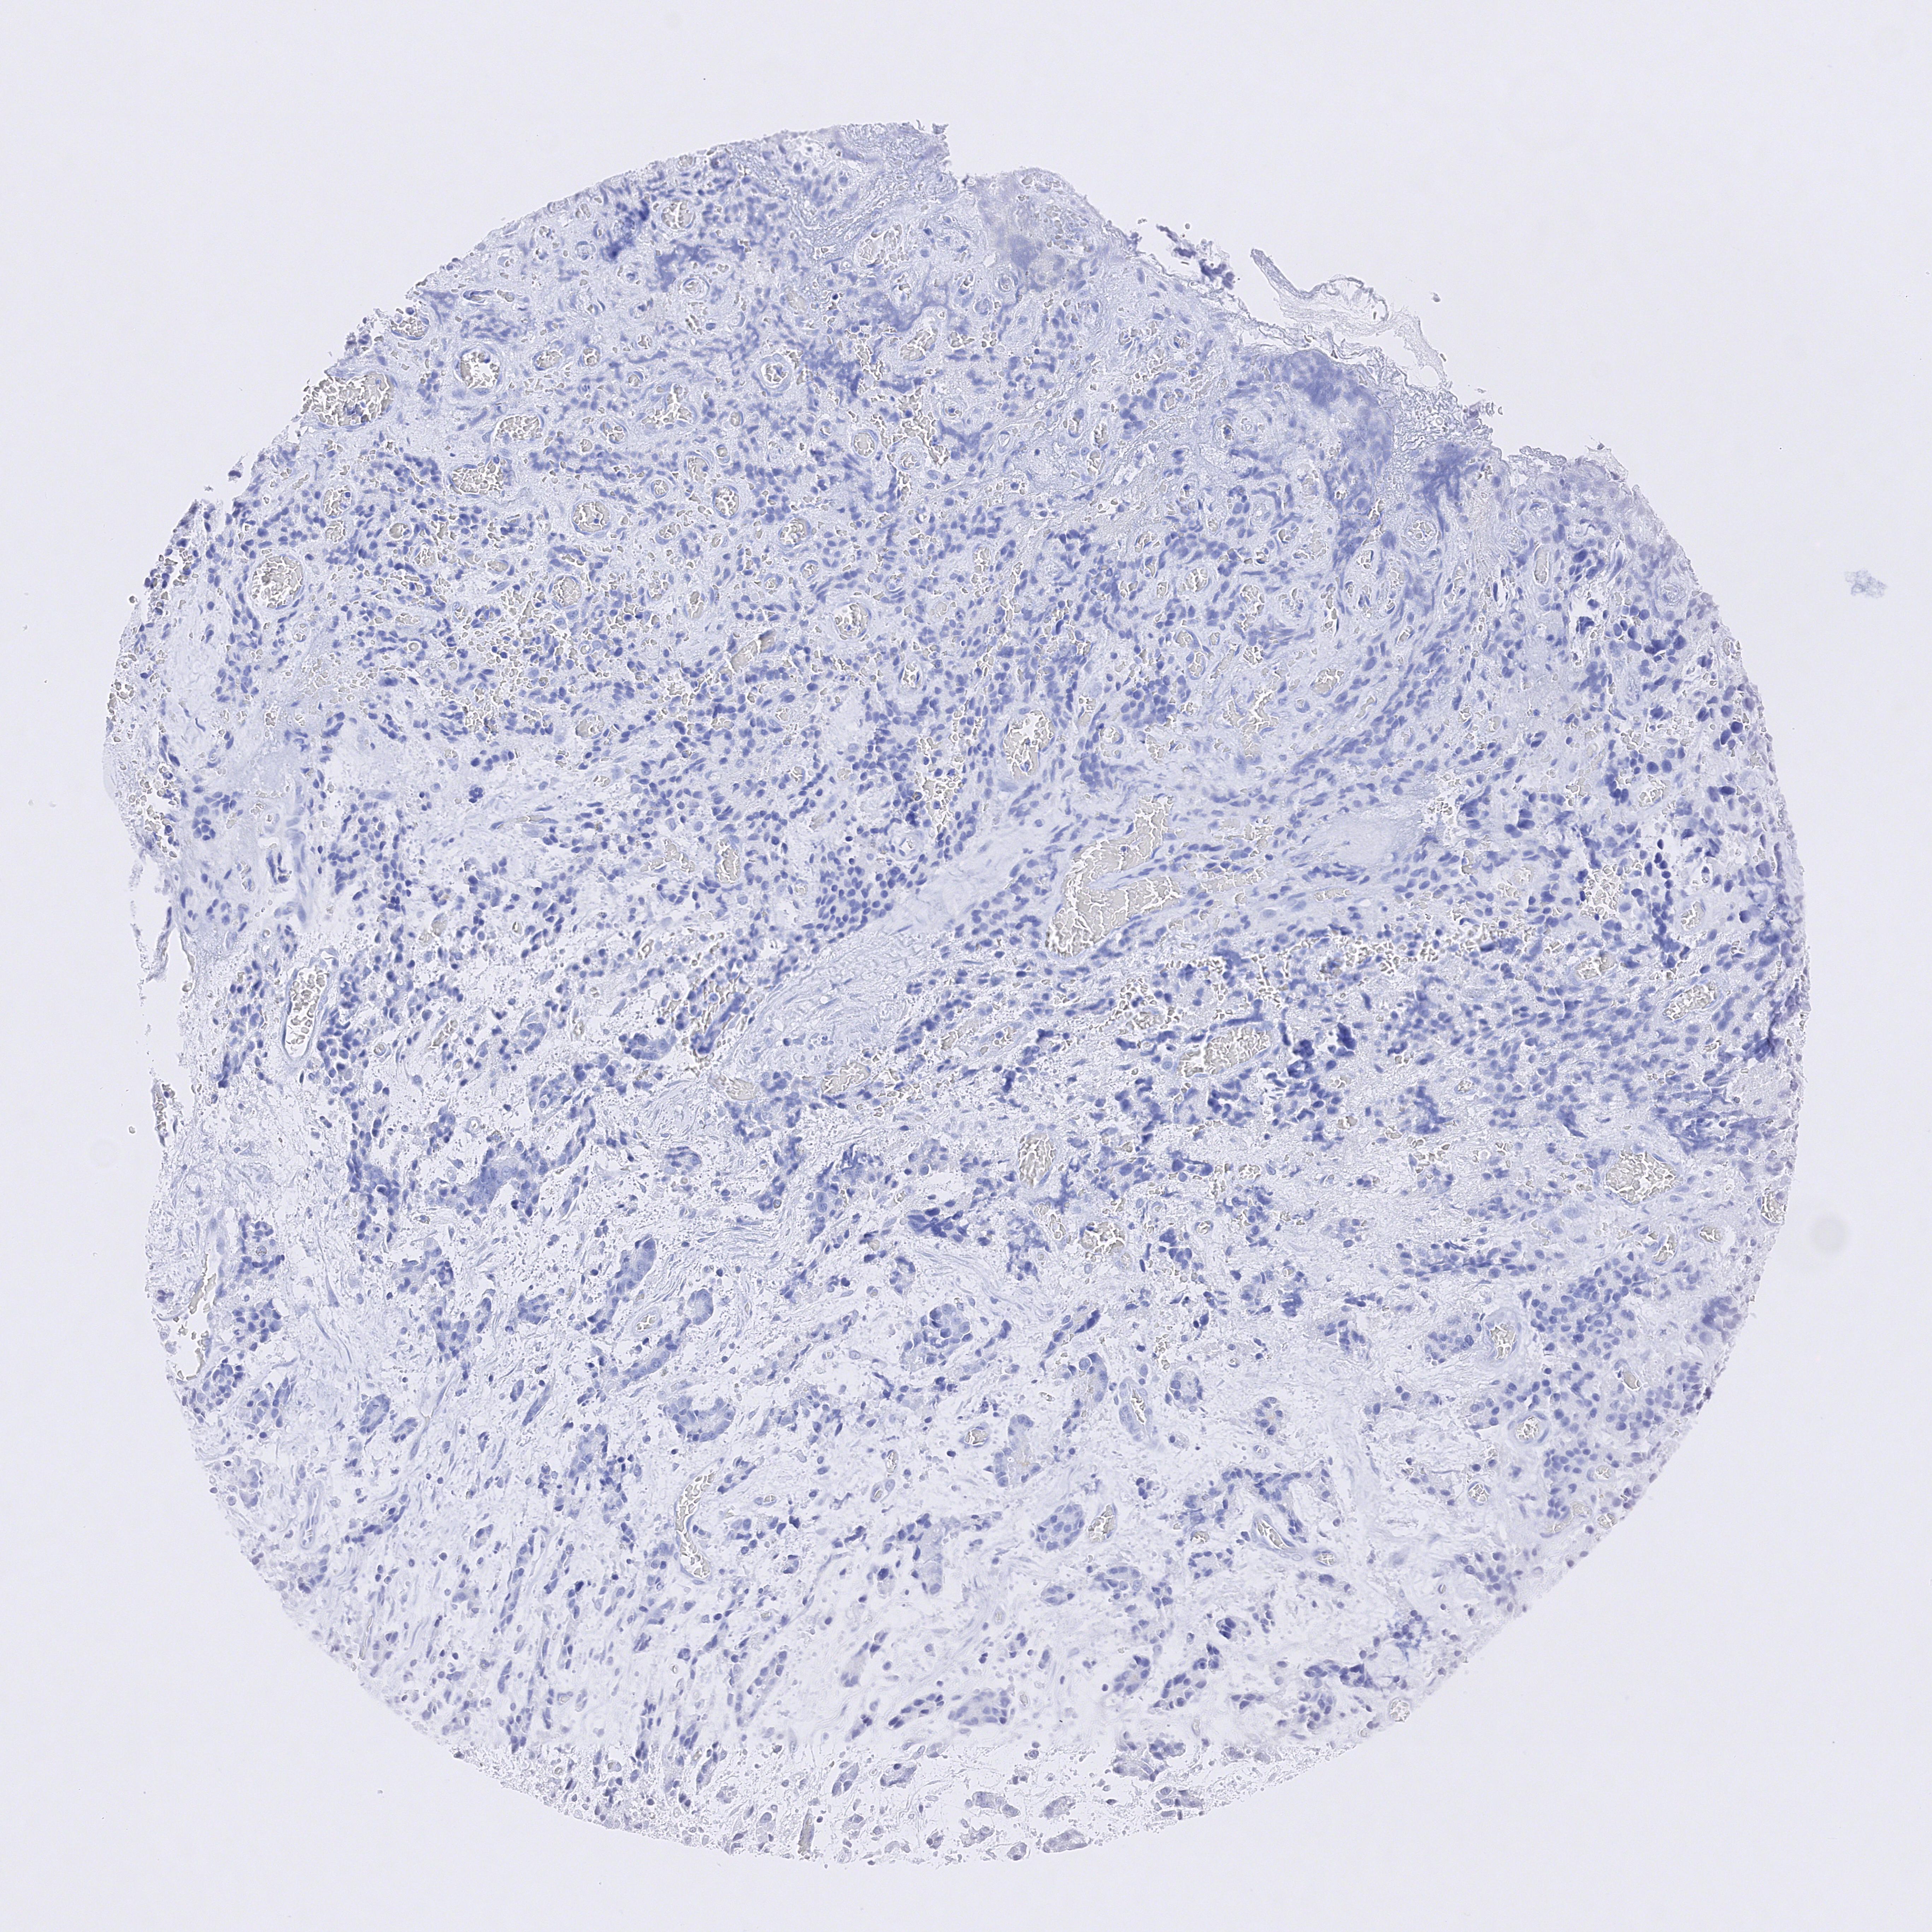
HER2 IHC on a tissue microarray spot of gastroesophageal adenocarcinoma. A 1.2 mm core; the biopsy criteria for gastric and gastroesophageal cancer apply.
HER2 score: 0
Interpretation: negative